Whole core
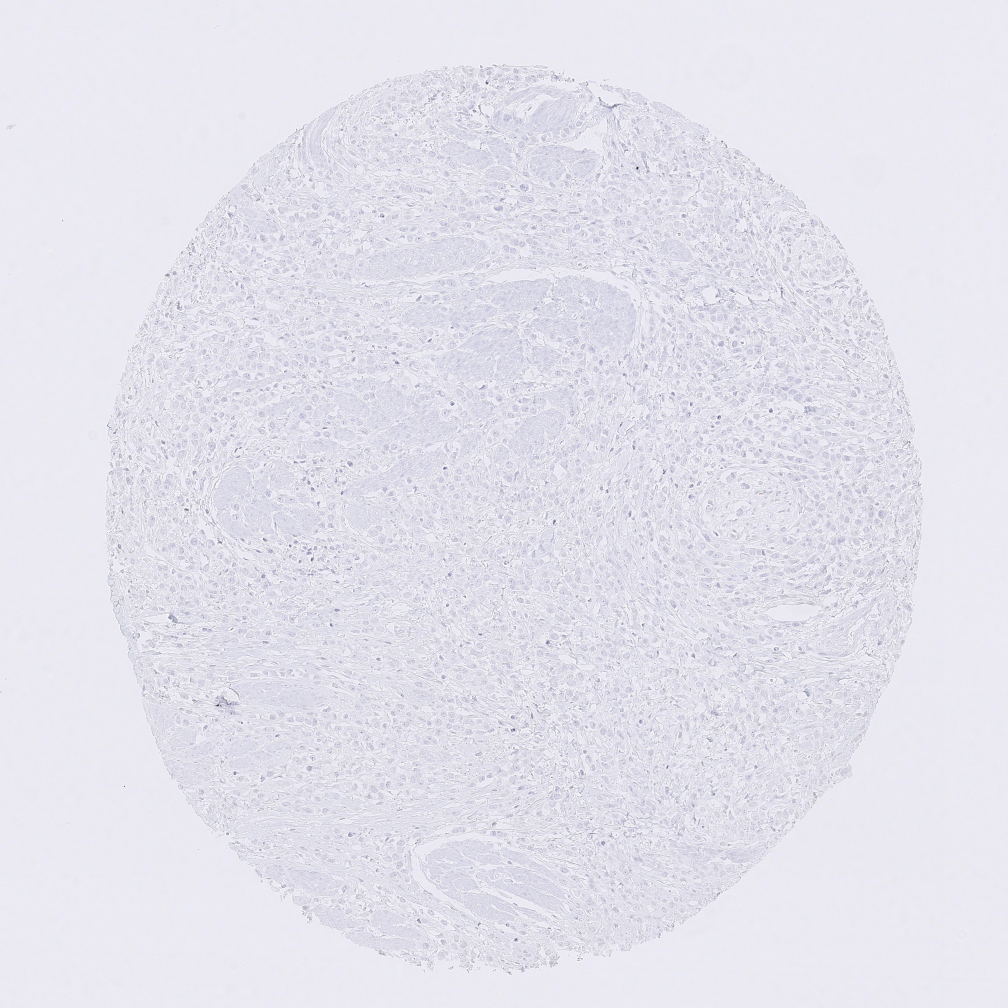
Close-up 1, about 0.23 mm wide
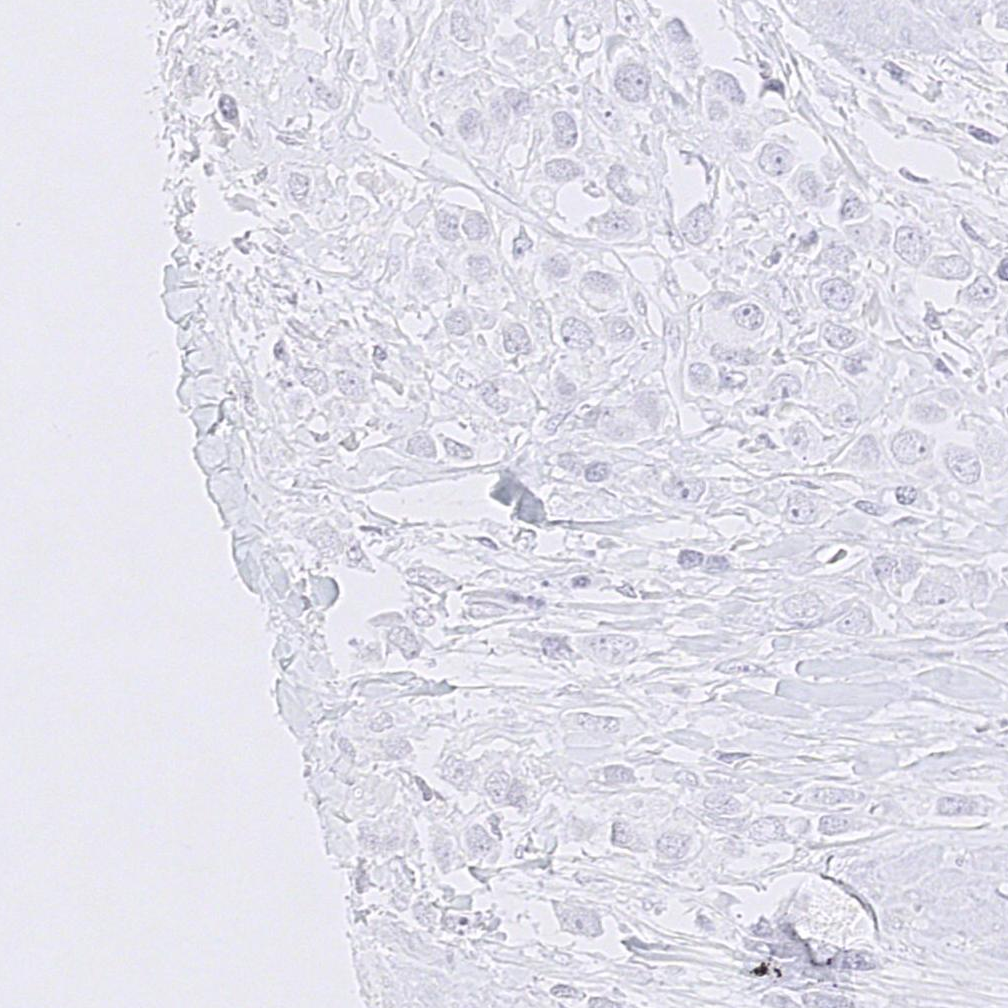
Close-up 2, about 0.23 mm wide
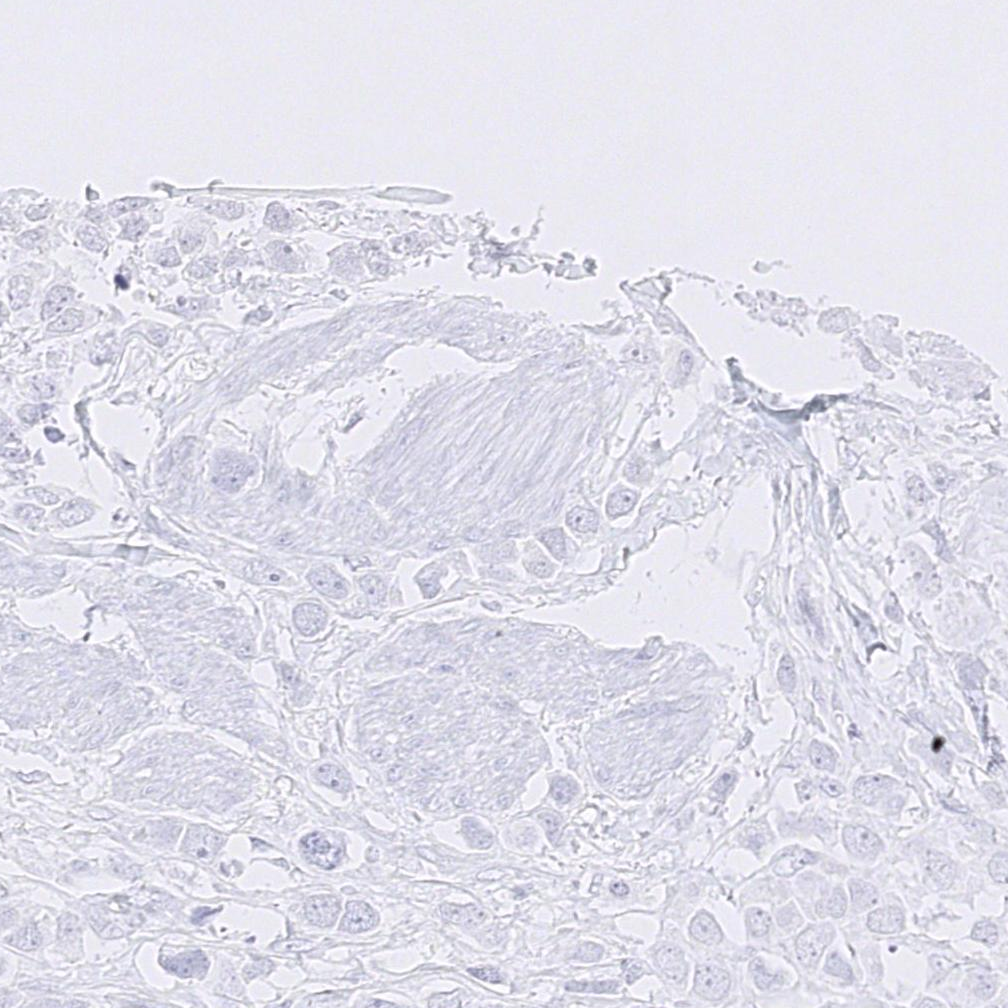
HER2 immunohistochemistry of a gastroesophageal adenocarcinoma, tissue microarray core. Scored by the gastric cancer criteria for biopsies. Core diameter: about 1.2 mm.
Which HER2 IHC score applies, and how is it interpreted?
IHC score: 0, negative. This score means no membrane staining, or staining in fewer than 5 tumor cells.